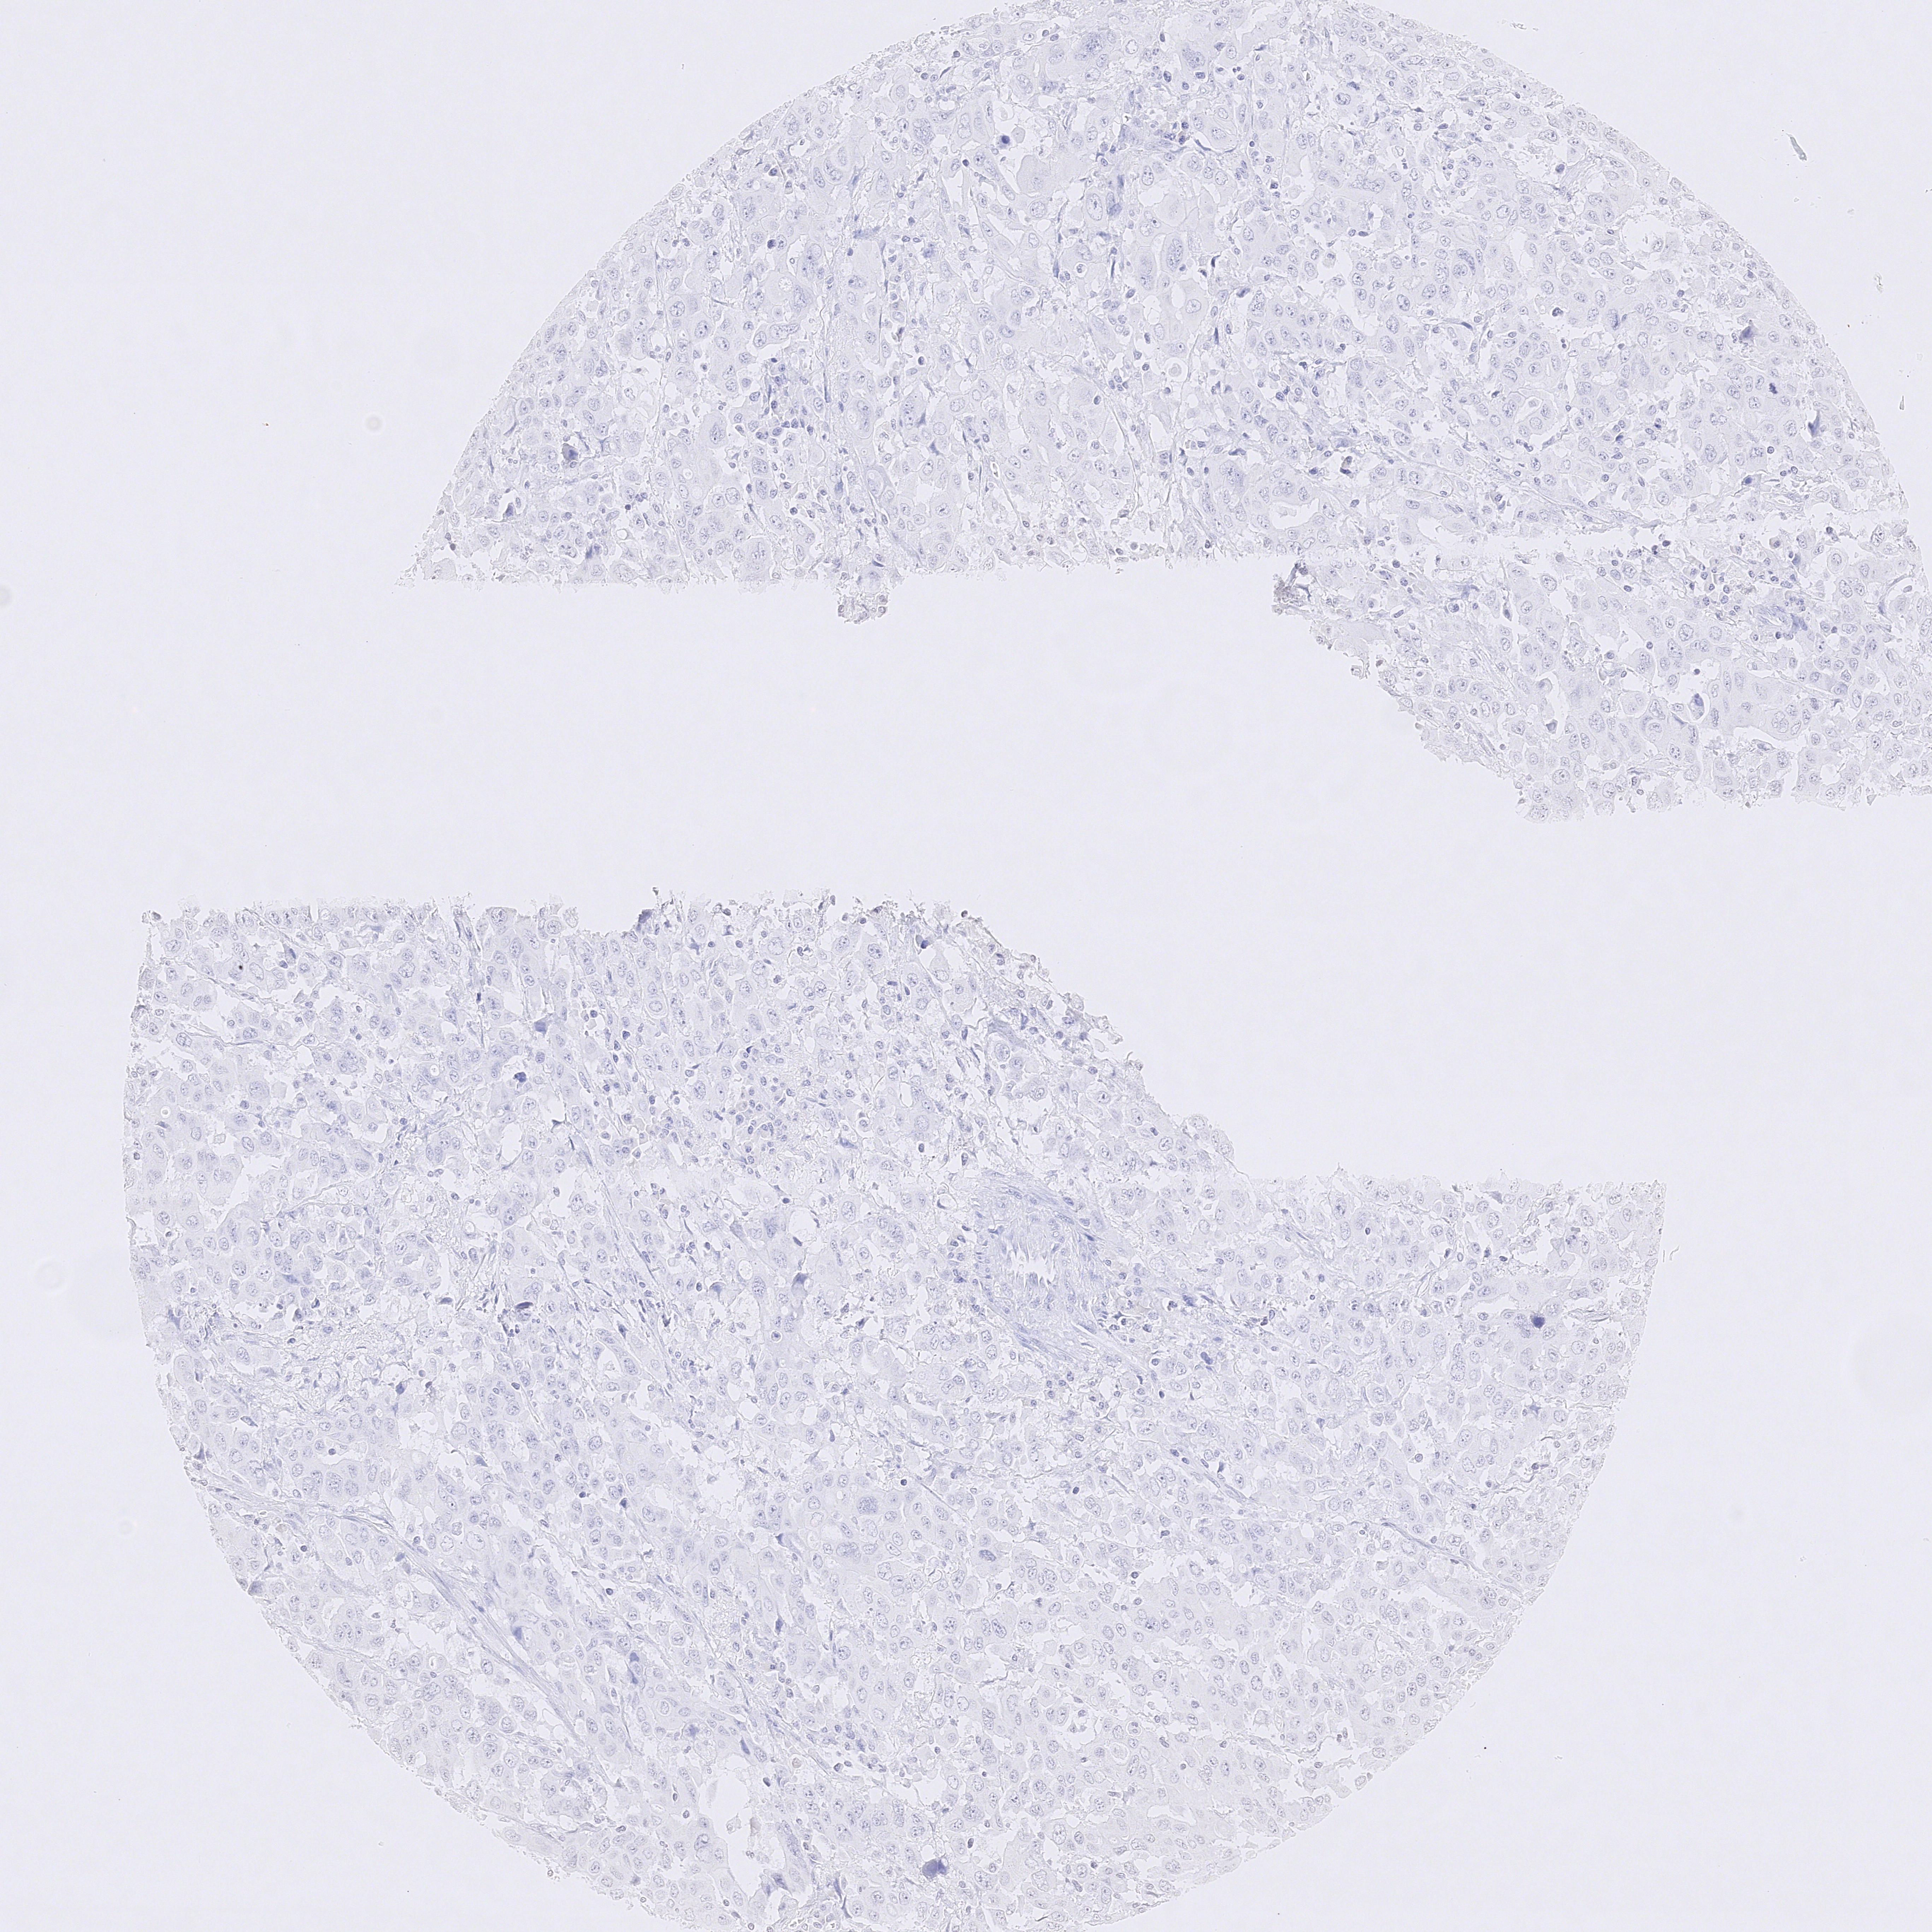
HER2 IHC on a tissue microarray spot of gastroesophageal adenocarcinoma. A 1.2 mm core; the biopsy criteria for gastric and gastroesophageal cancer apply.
HER2 score: 0
Interpretation: negative